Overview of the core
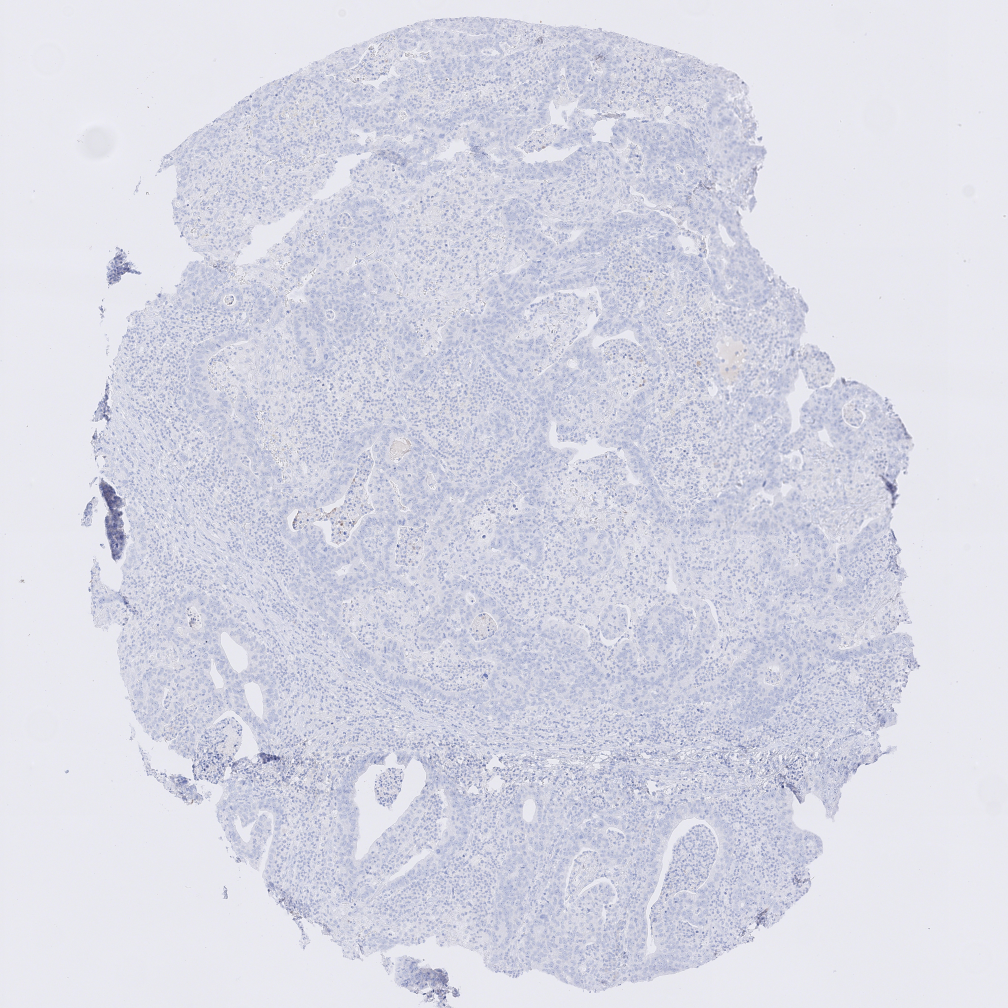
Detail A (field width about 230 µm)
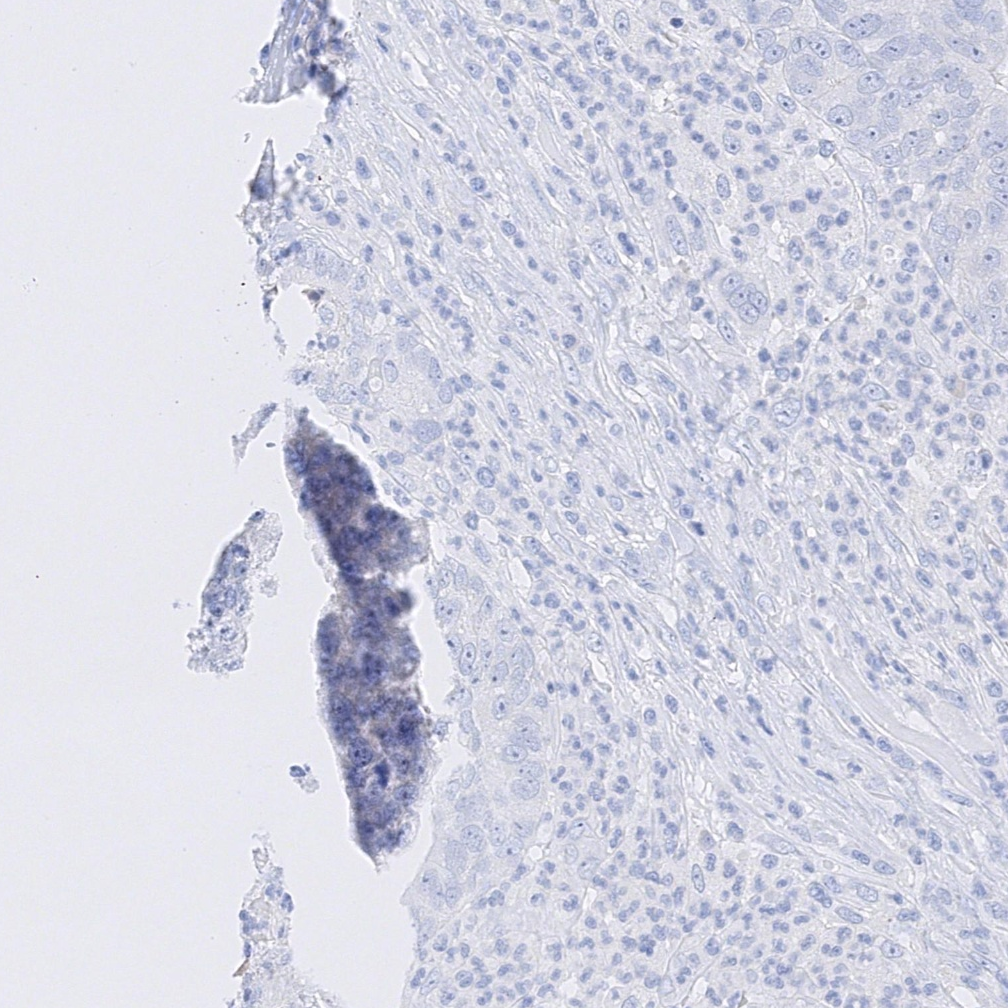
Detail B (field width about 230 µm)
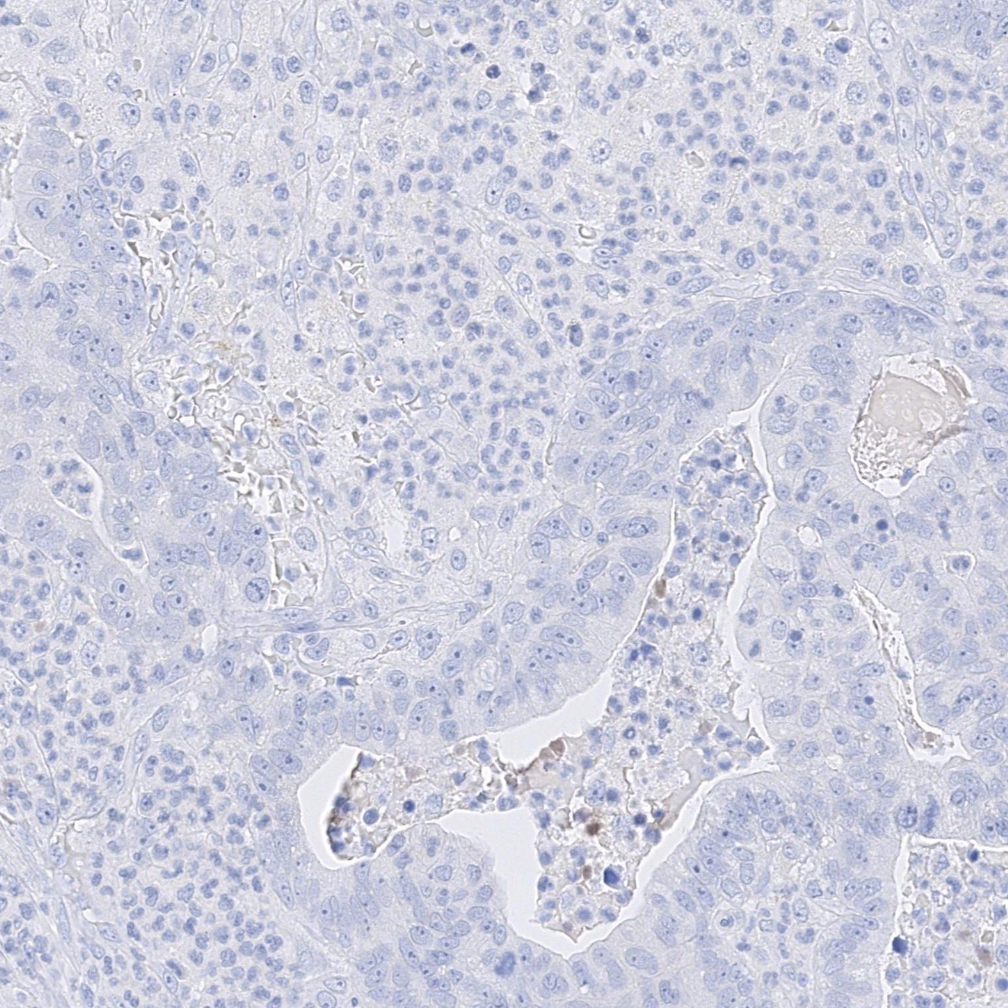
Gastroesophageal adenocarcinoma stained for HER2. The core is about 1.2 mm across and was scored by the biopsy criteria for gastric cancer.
This core's HER2 status is negative.